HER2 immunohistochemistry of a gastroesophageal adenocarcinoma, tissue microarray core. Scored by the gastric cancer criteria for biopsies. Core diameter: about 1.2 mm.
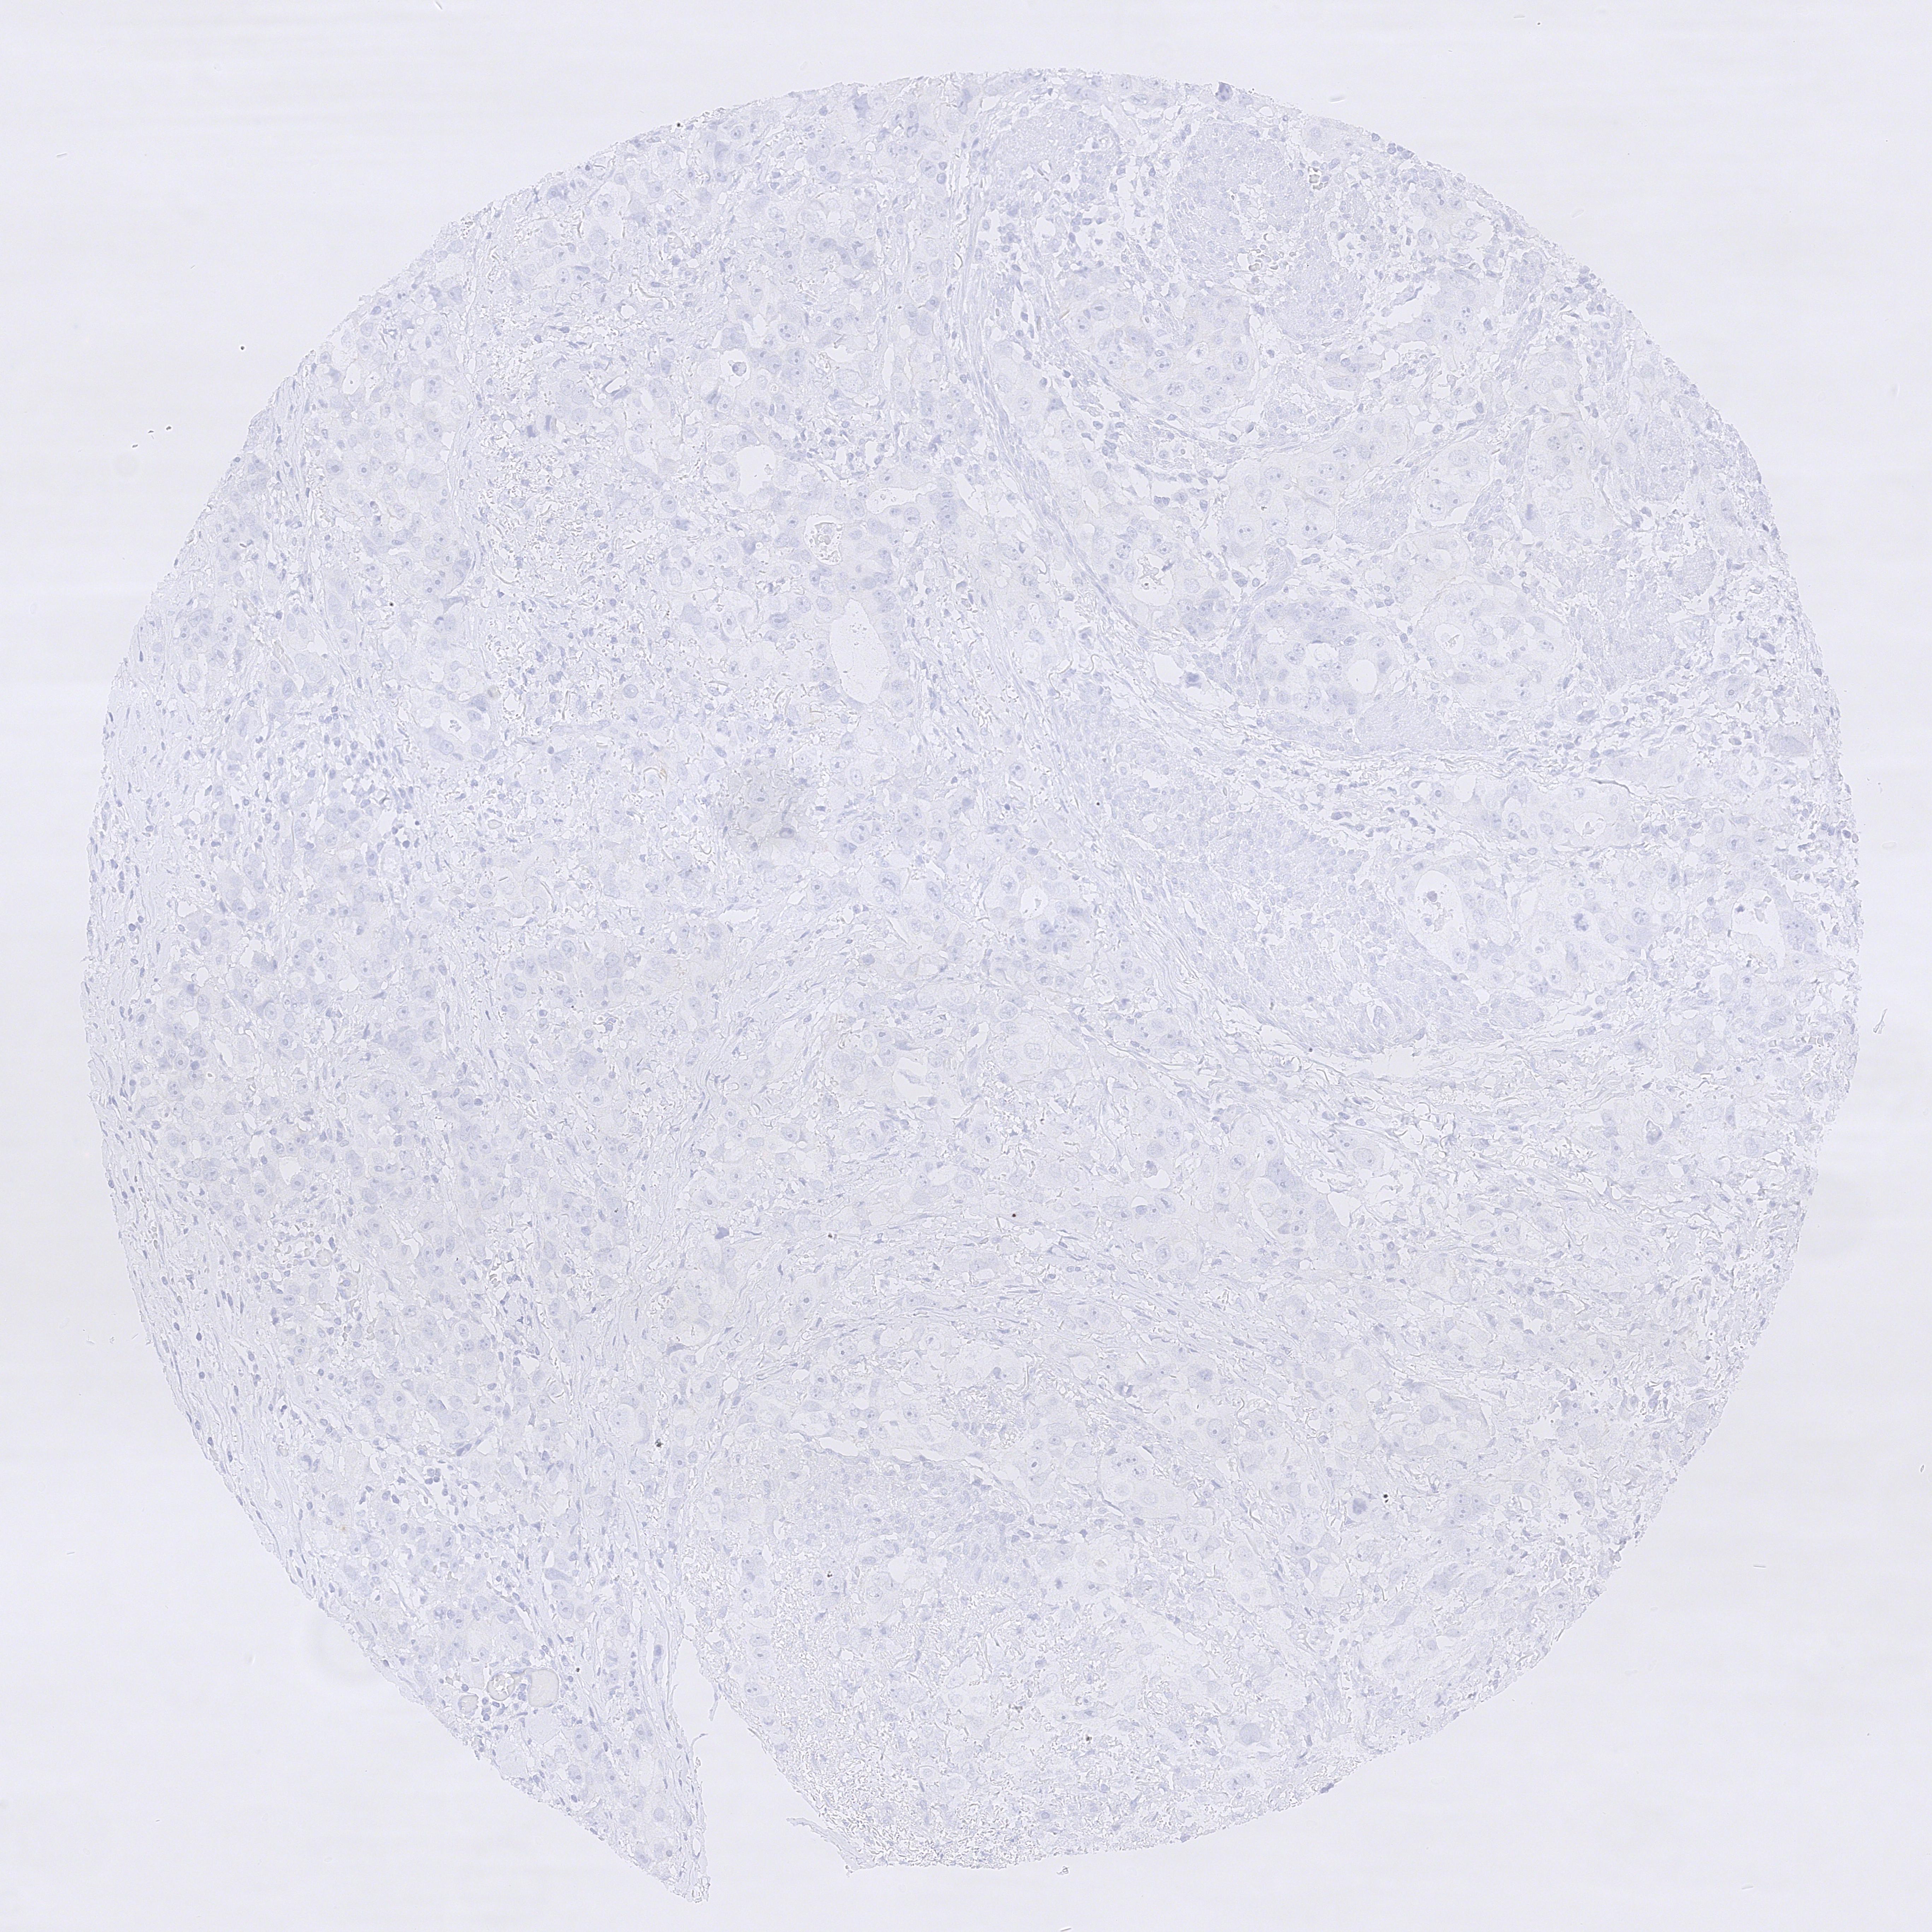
HER2 score: 0 (negative).